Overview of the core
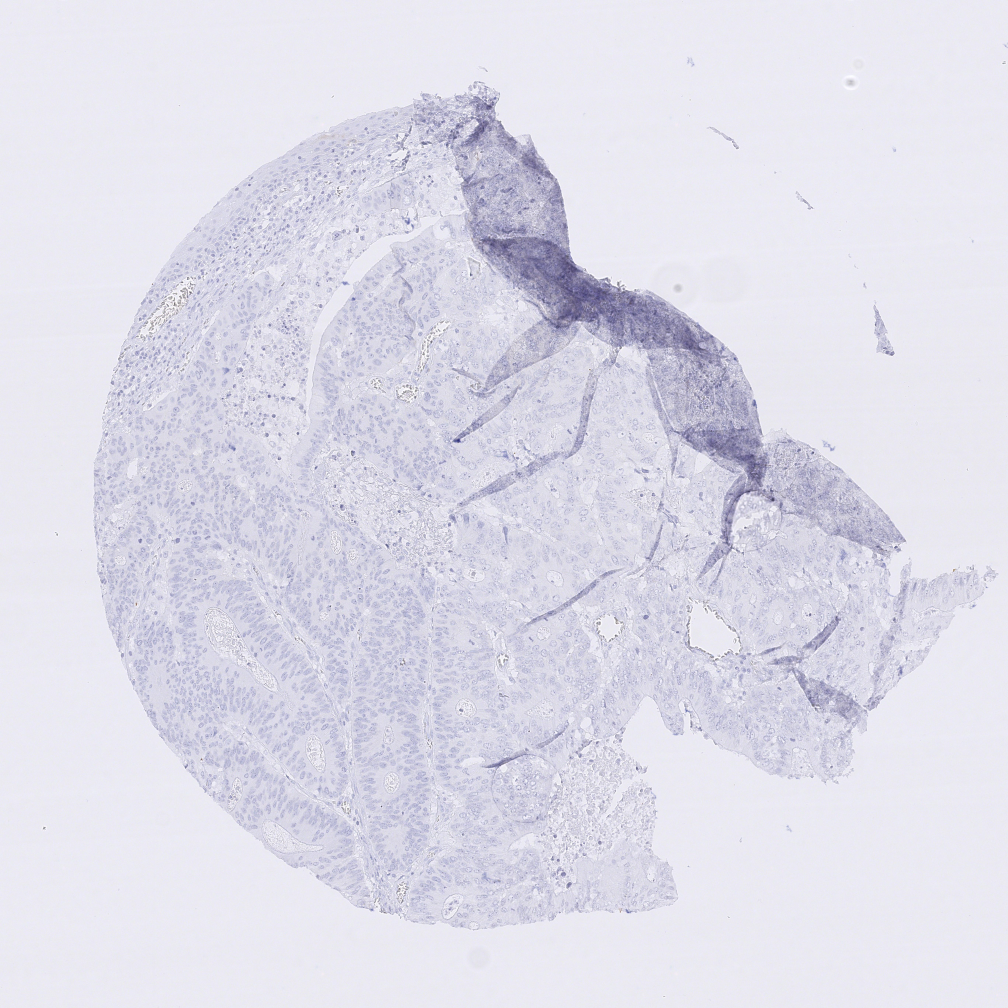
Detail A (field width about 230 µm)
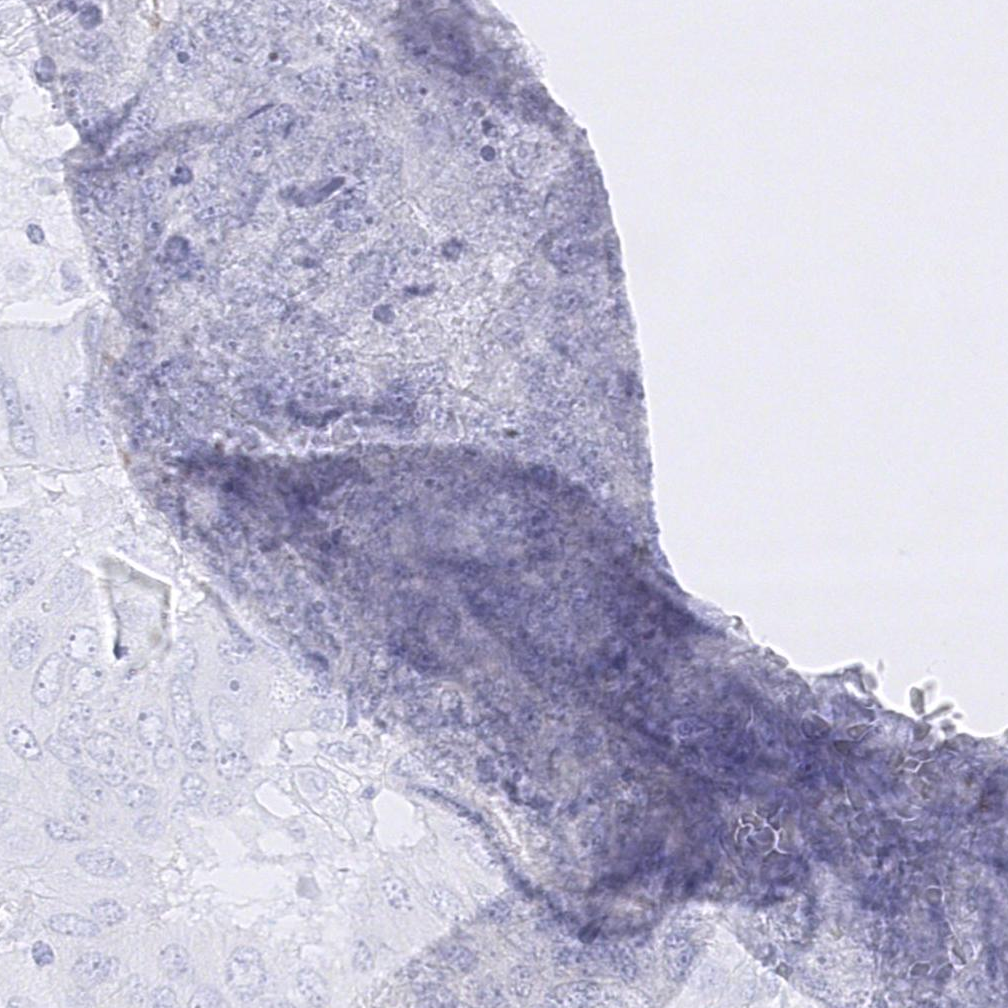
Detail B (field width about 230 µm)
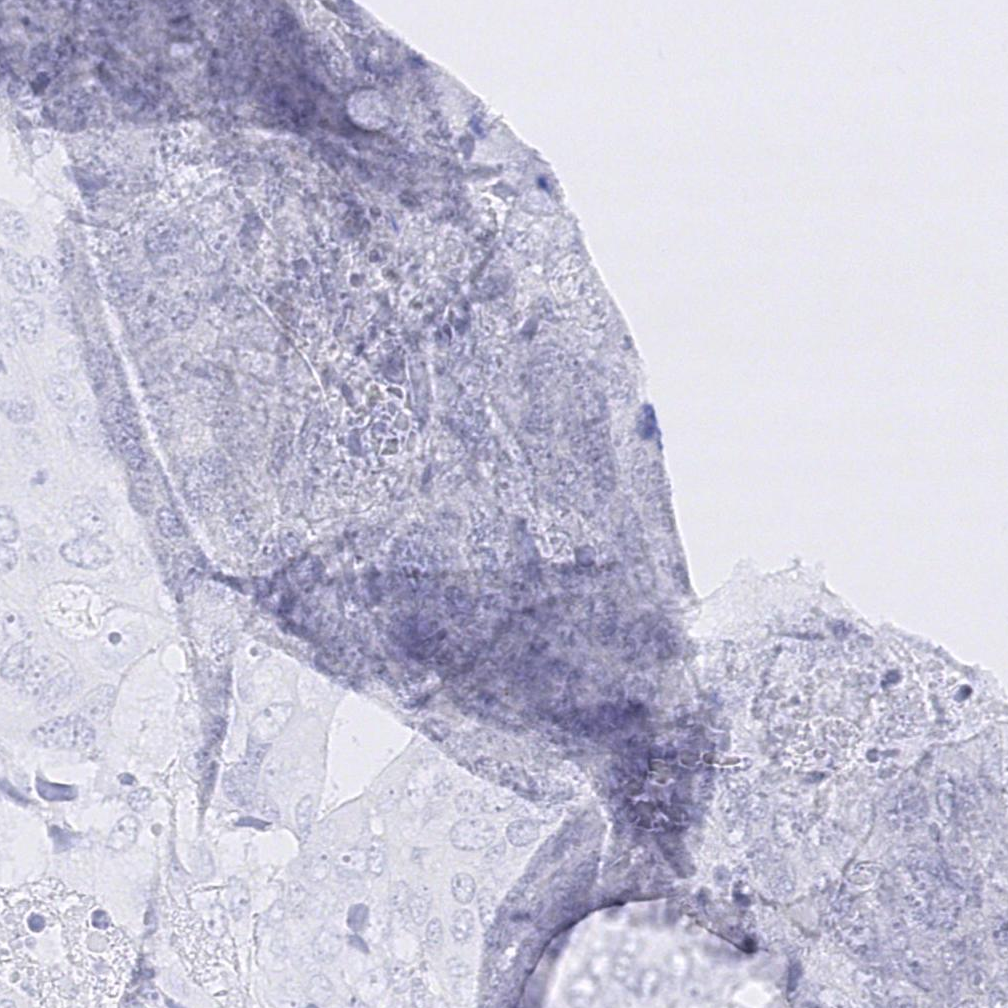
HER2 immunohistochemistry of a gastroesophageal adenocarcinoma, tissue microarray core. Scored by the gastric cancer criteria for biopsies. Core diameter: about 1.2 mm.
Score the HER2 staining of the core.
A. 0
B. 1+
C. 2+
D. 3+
A. 0